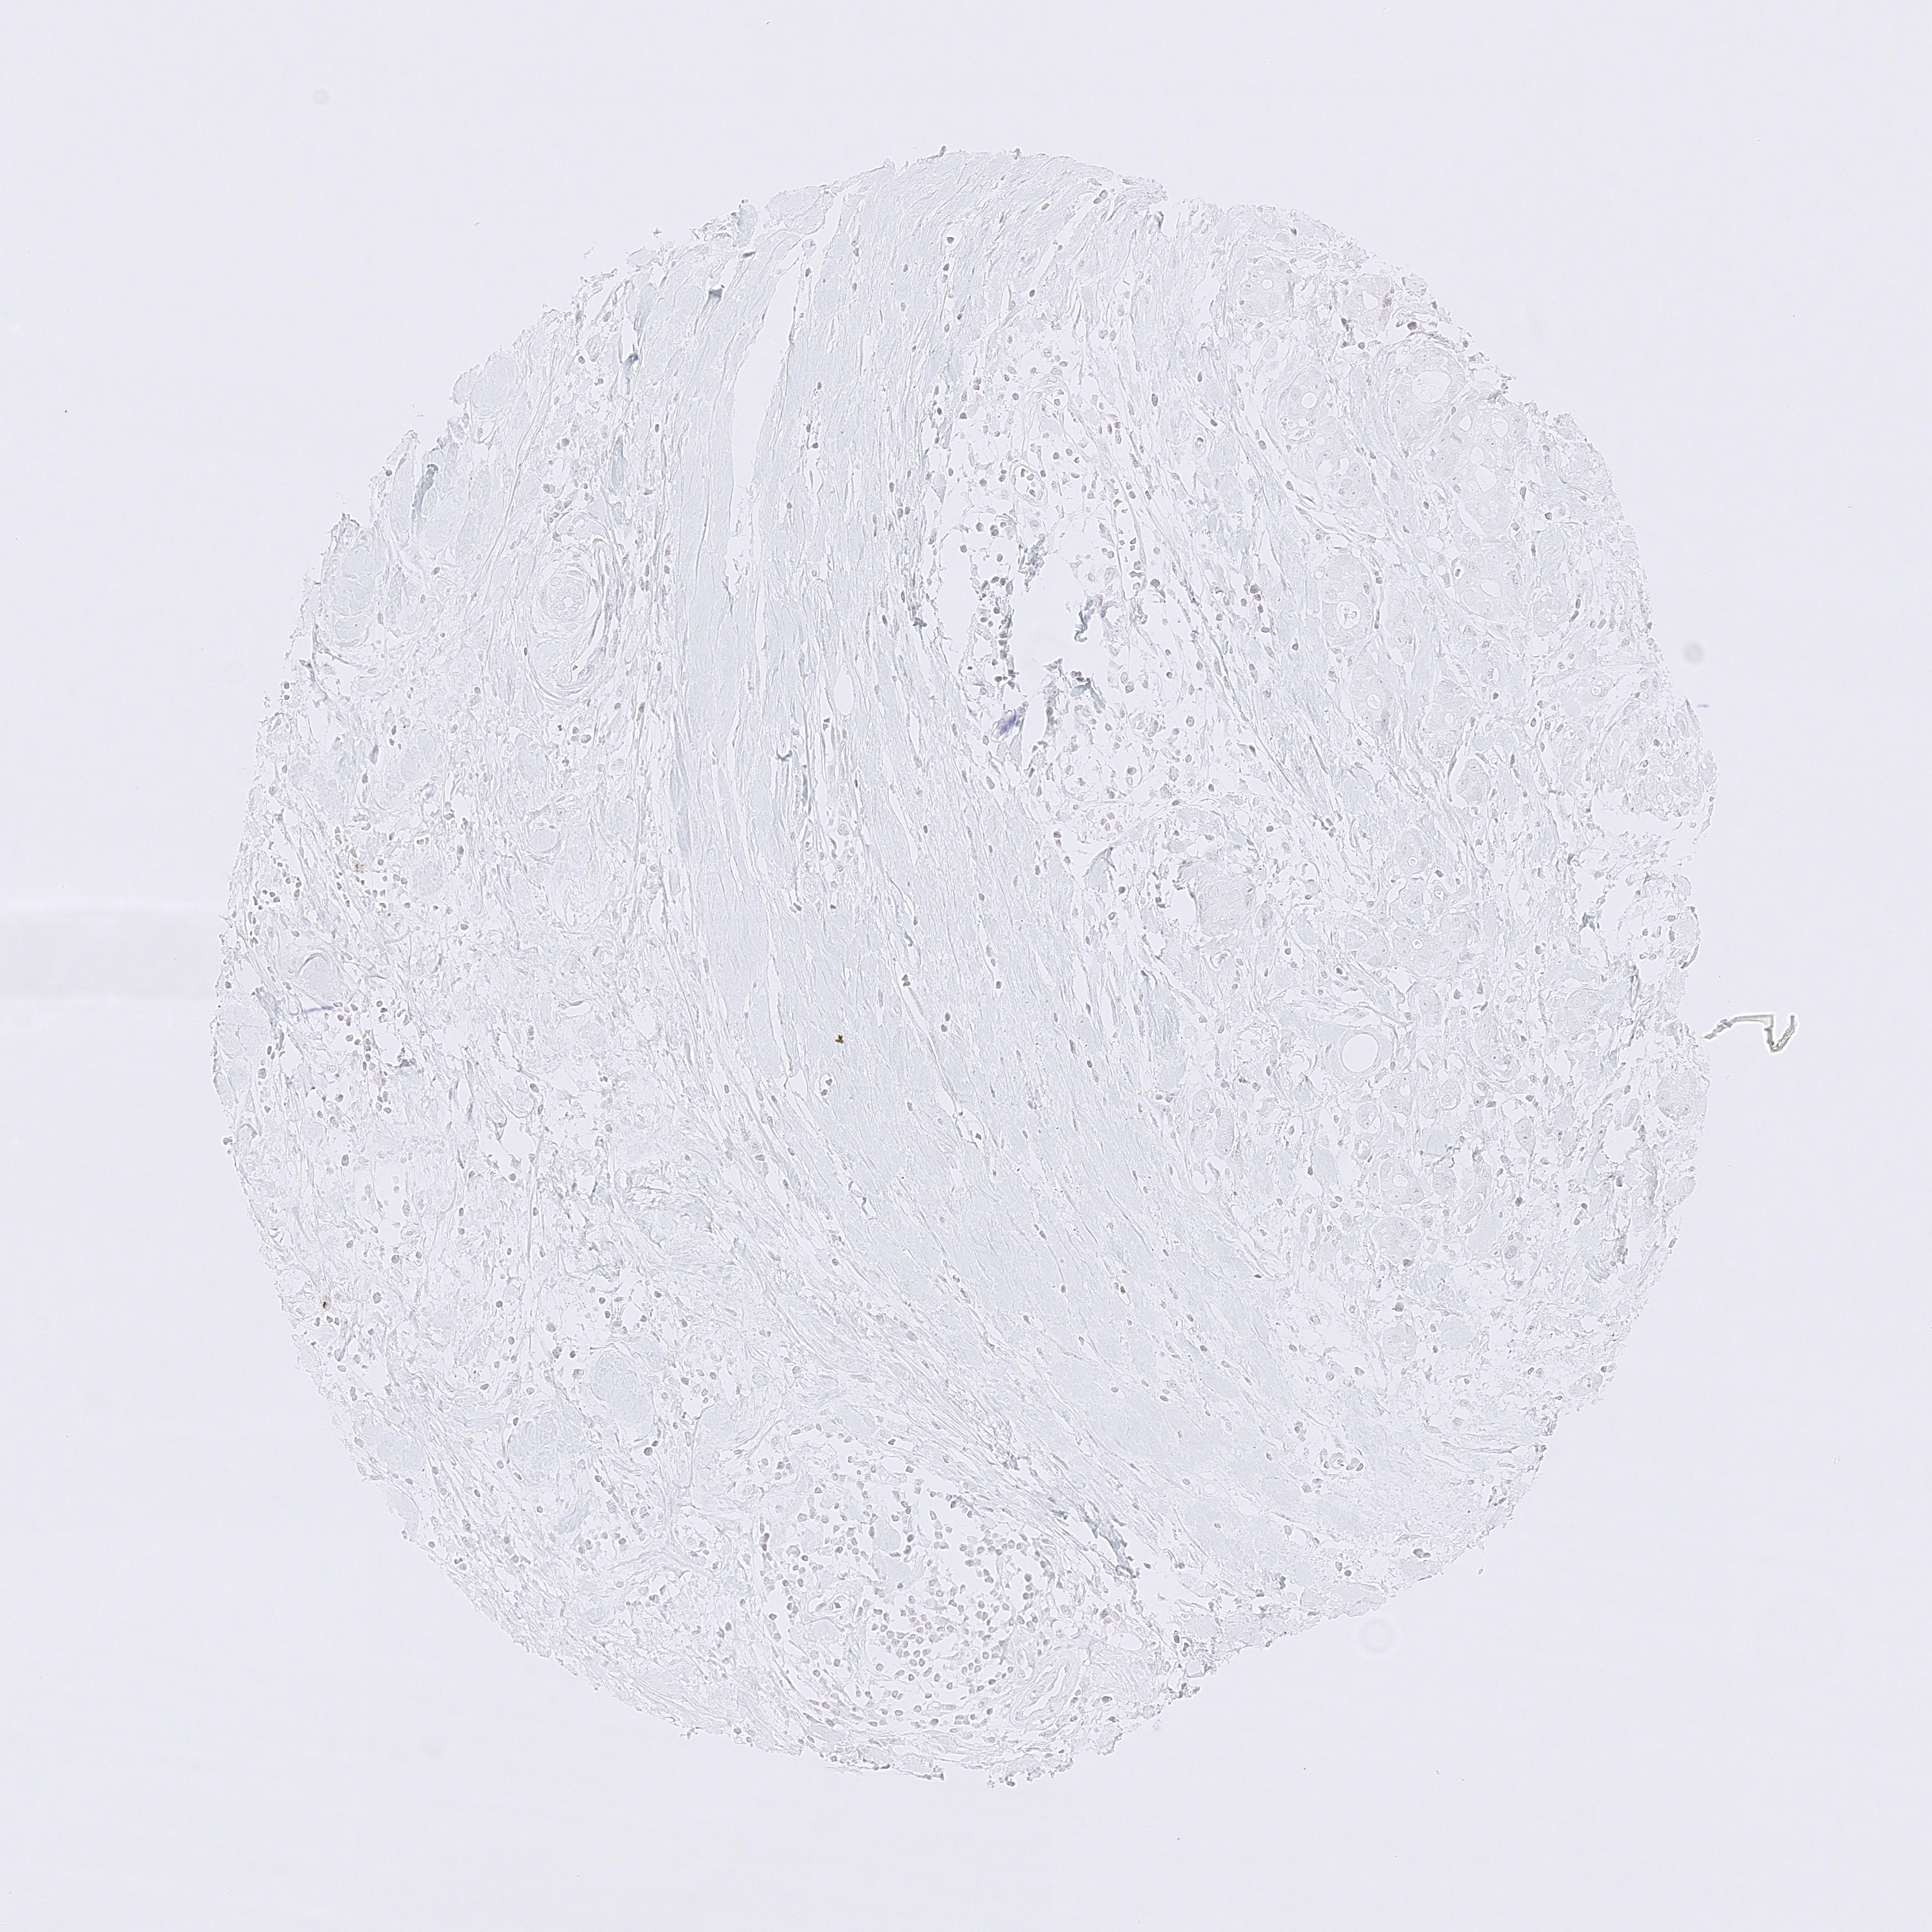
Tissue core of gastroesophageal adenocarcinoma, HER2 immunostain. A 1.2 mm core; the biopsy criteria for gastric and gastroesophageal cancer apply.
Negative for HER2 by immunohistochemistry (score 0).